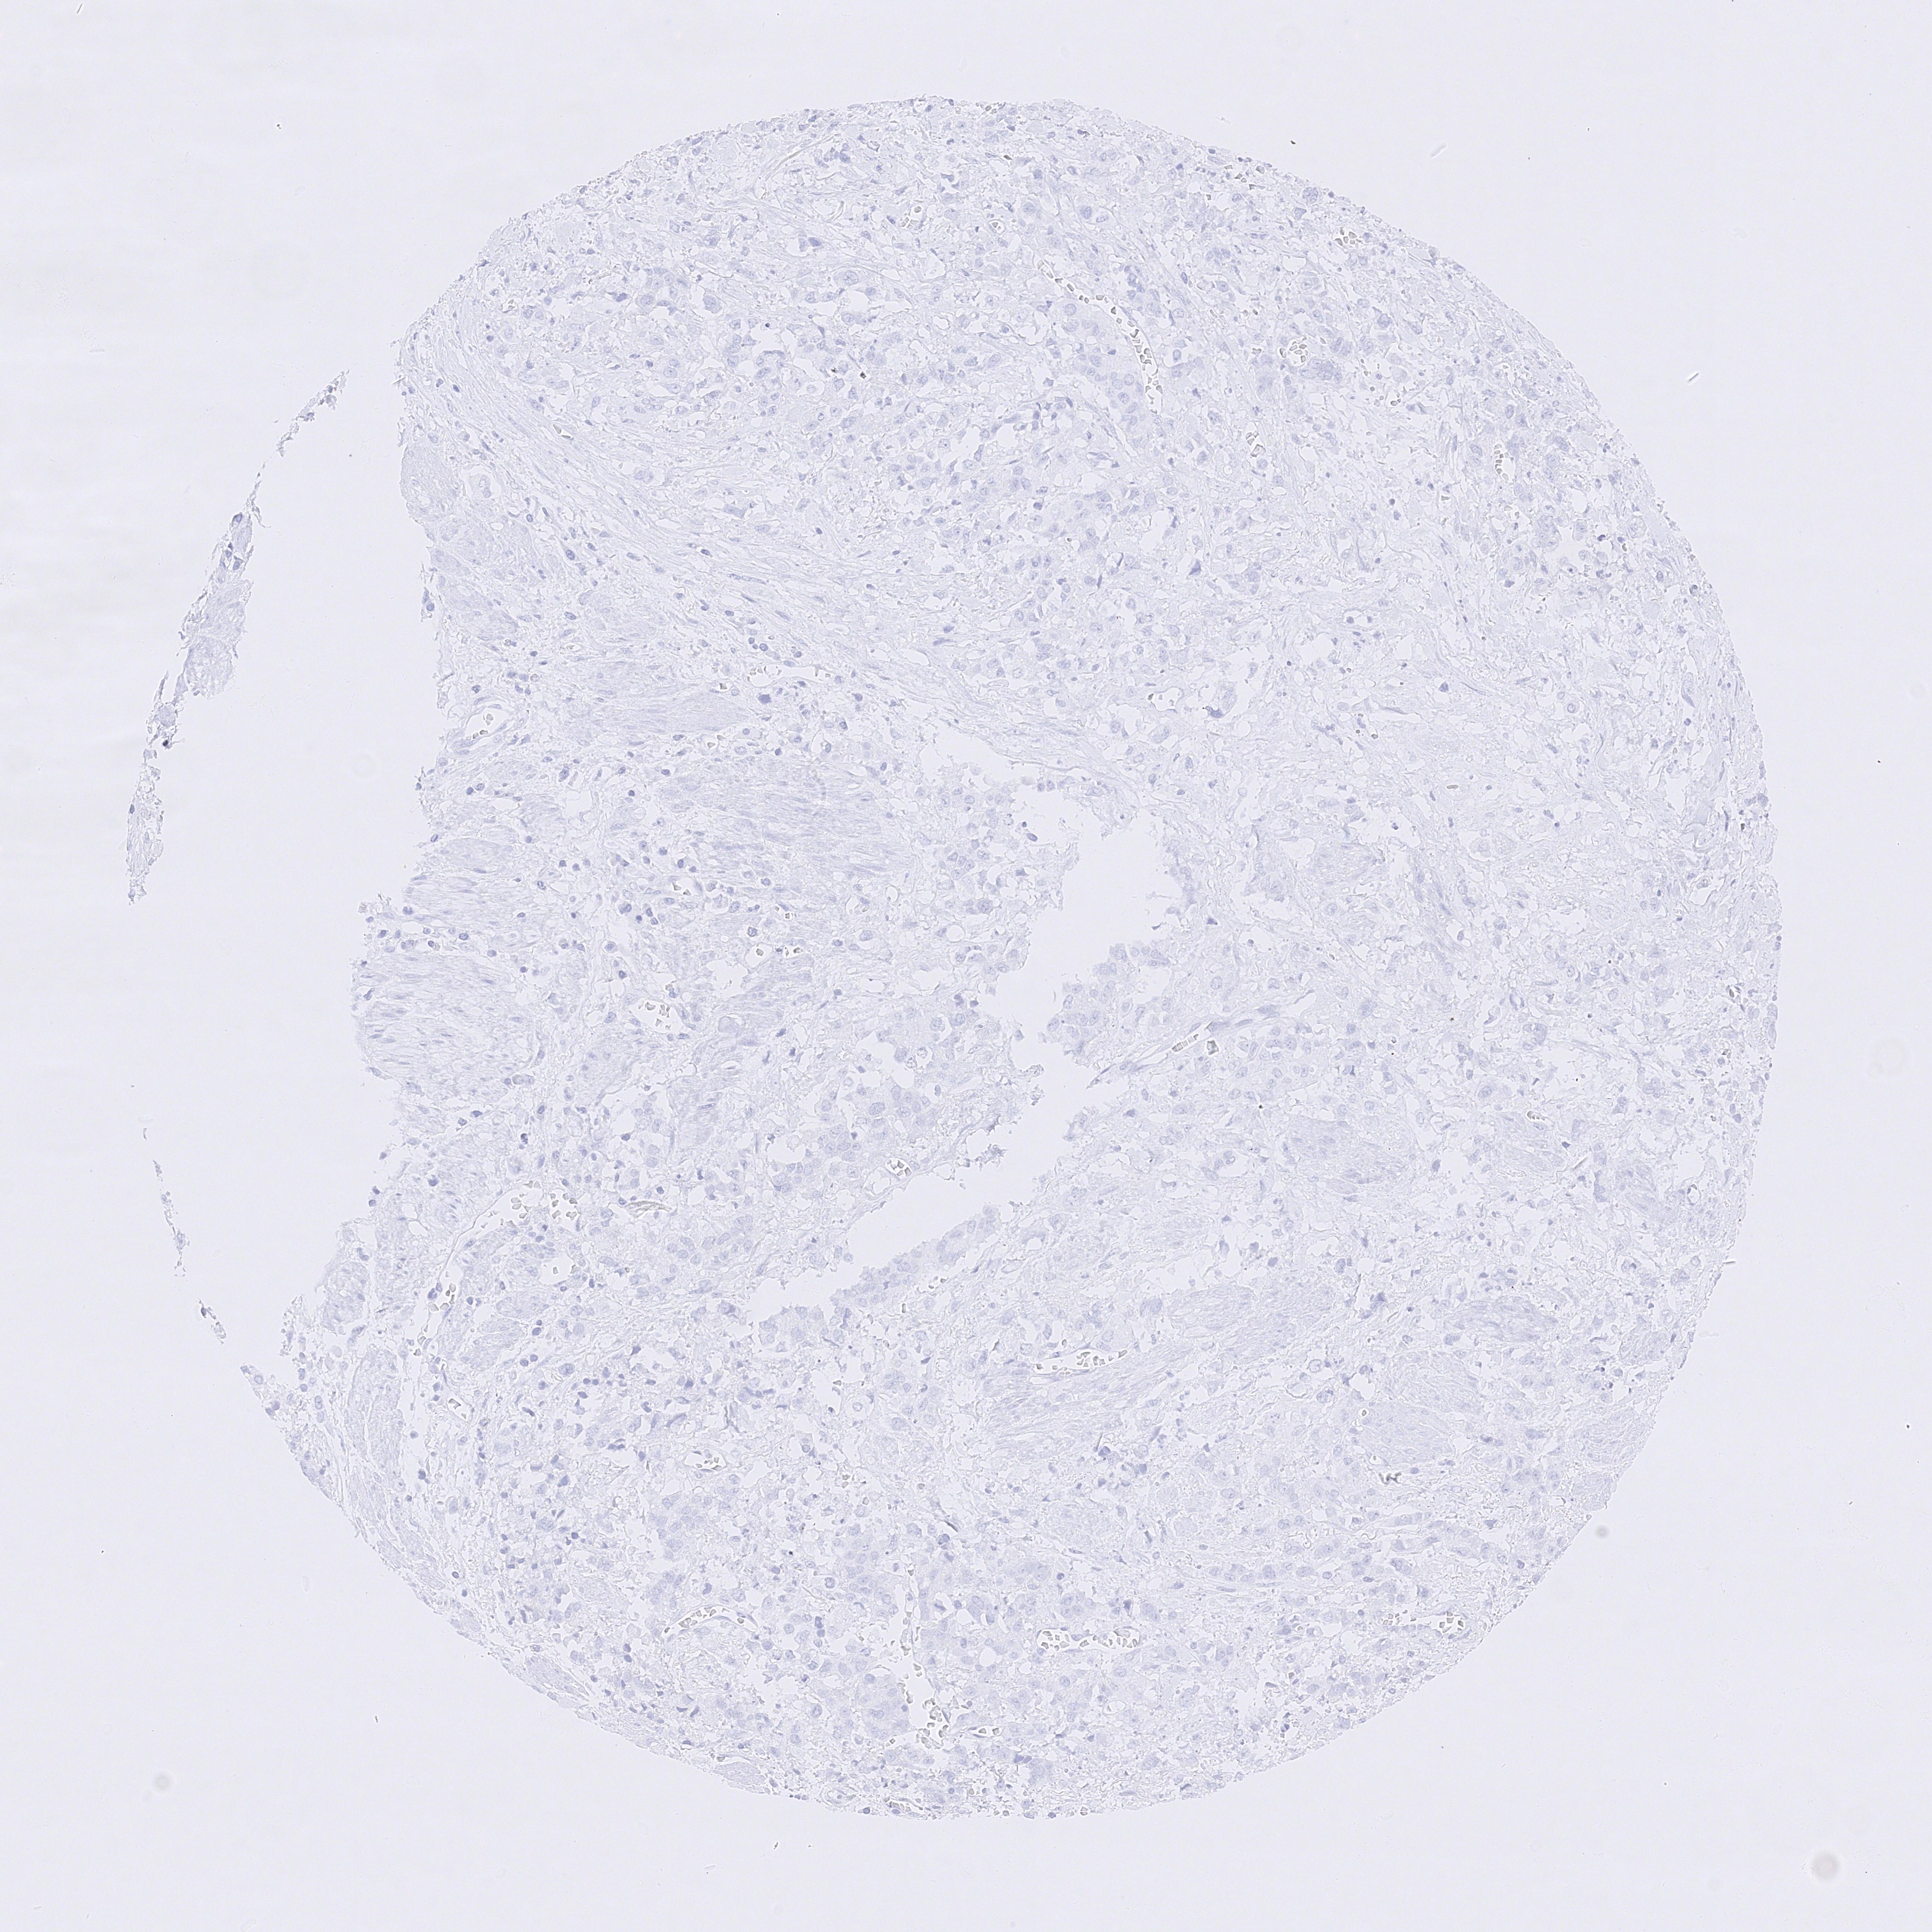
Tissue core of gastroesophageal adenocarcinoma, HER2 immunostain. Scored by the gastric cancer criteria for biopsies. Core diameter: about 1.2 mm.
HER2 score: 0, negative. This score means no membrane staining, or staining in fewer than 5 tumor cells.